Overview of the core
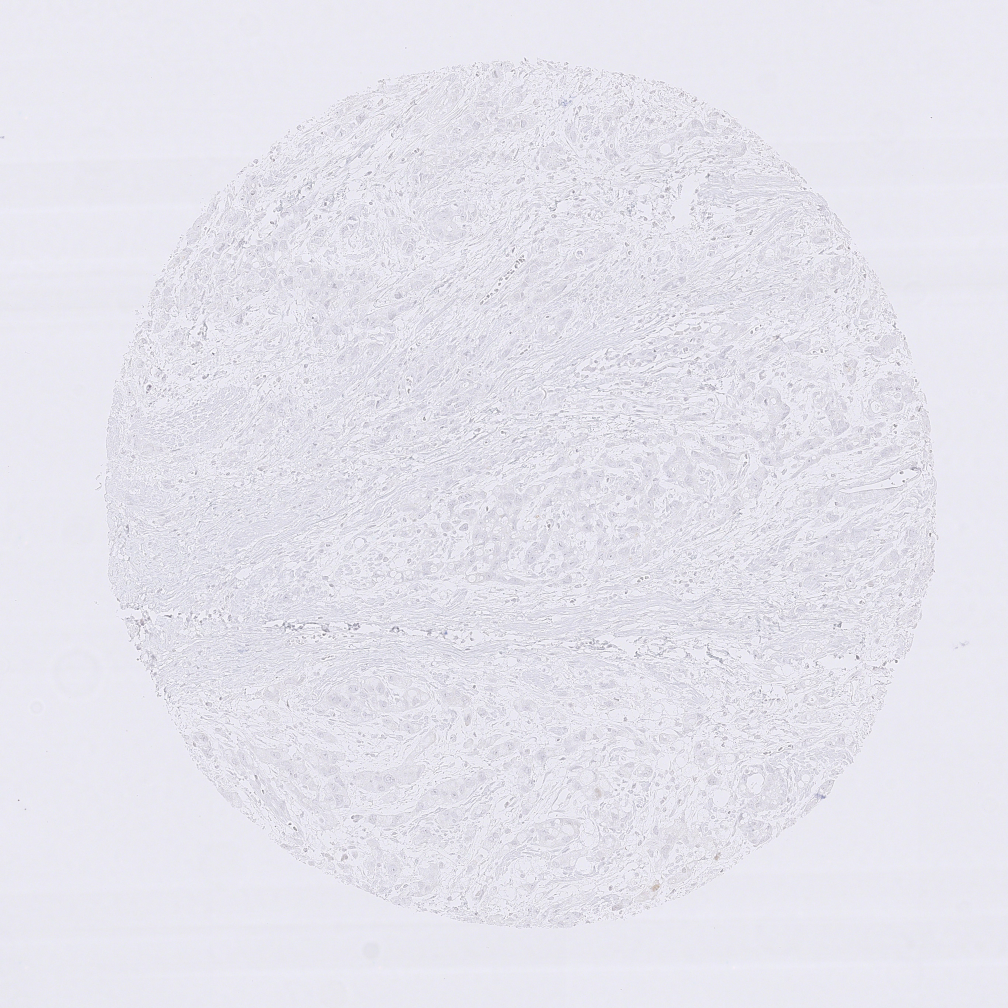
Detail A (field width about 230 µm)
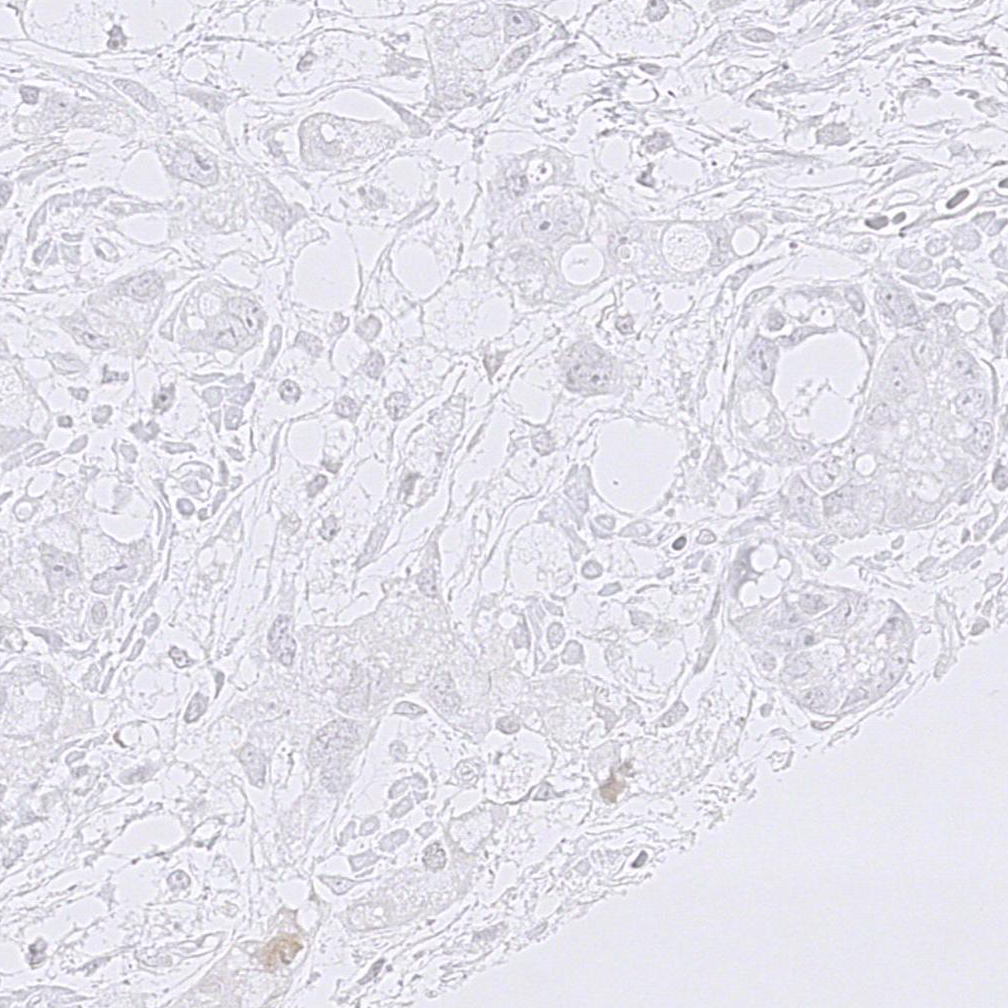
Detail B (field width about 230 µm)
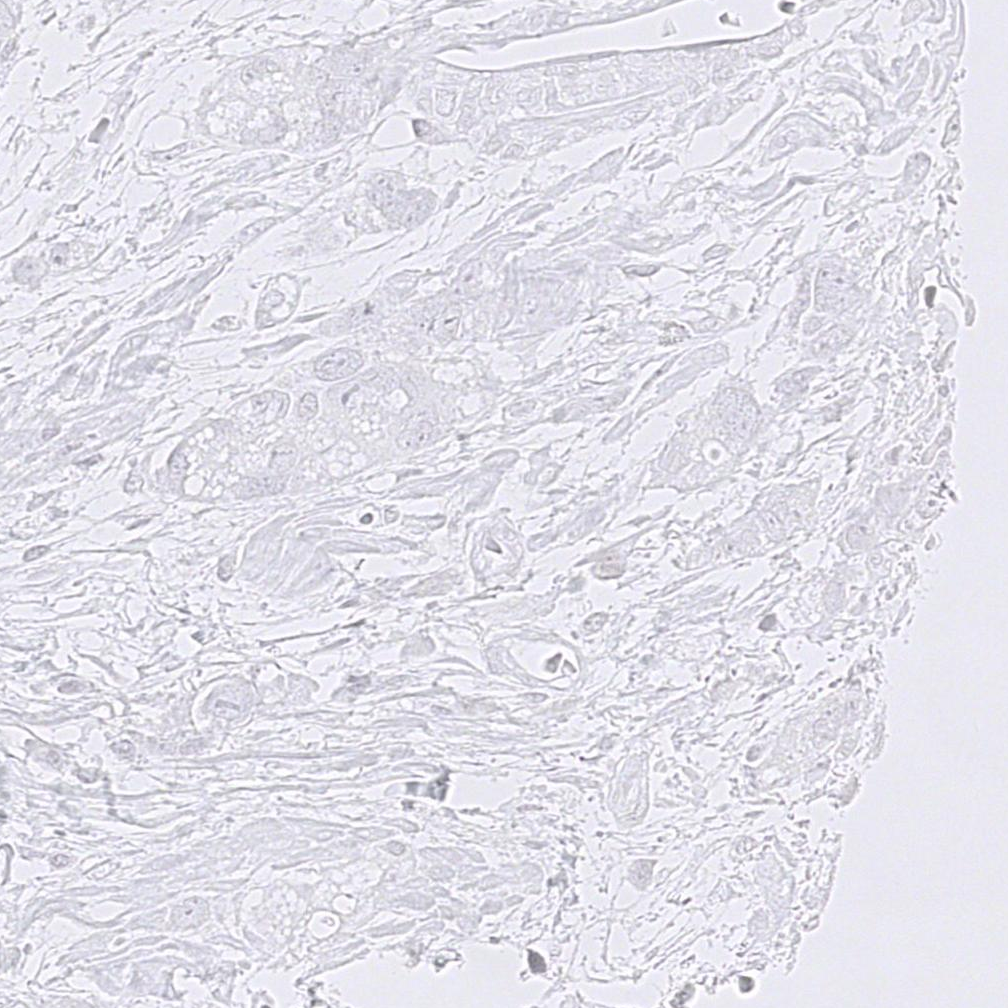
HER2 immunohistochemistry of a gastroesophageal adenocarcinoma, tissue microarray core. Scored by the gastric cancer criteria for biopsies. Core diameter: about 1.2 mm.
HER2 score: 0
Interpretation: negative